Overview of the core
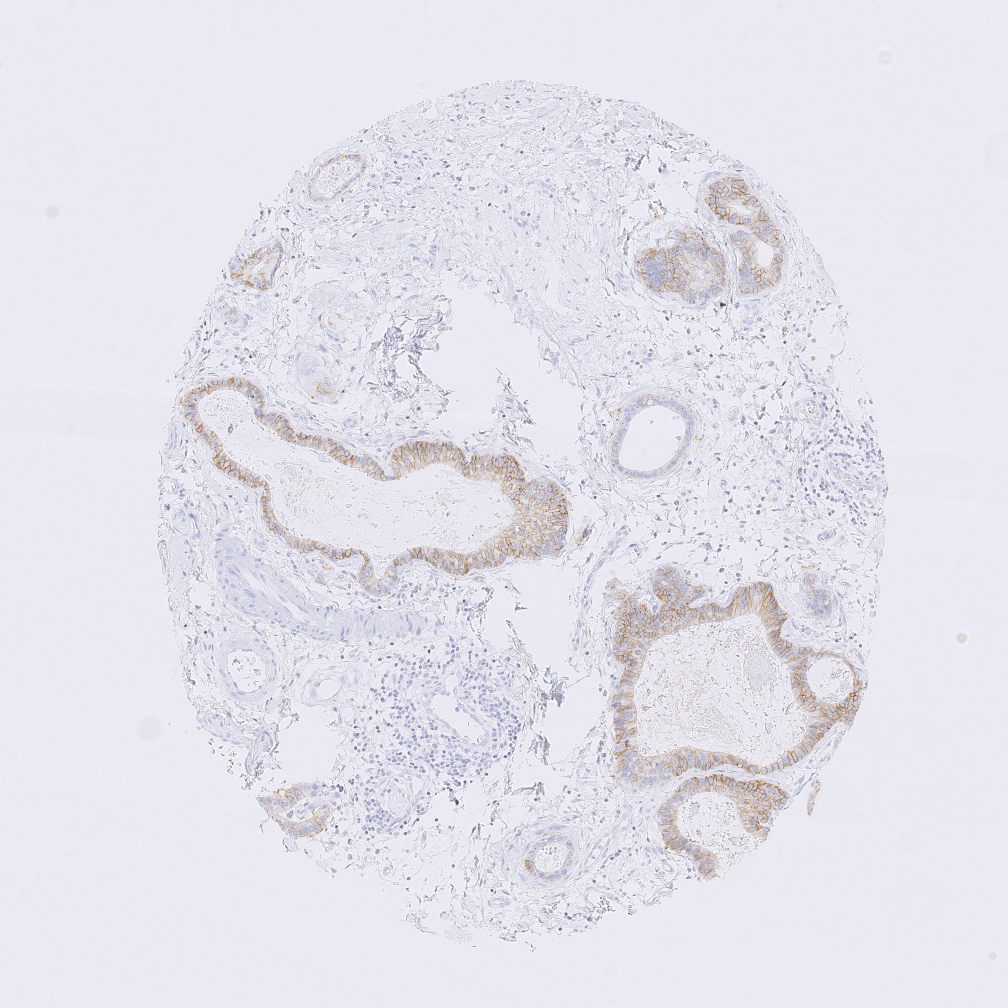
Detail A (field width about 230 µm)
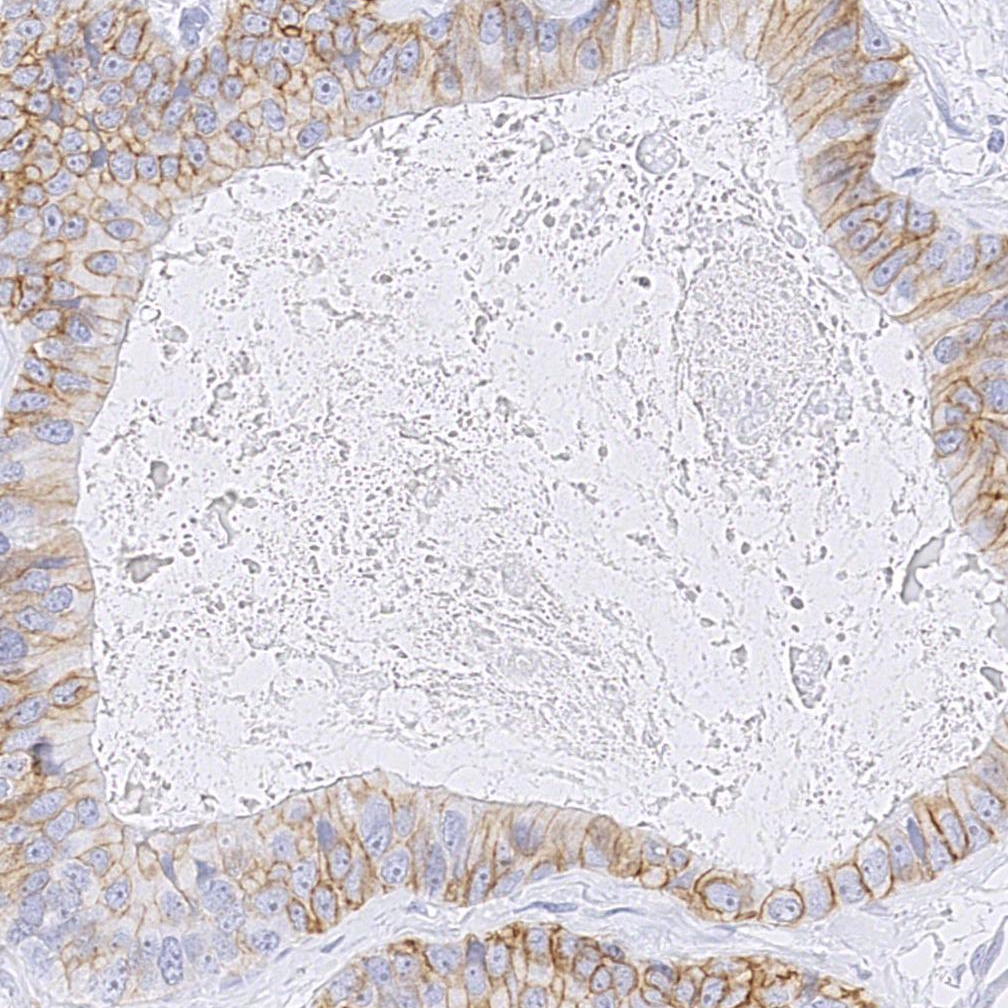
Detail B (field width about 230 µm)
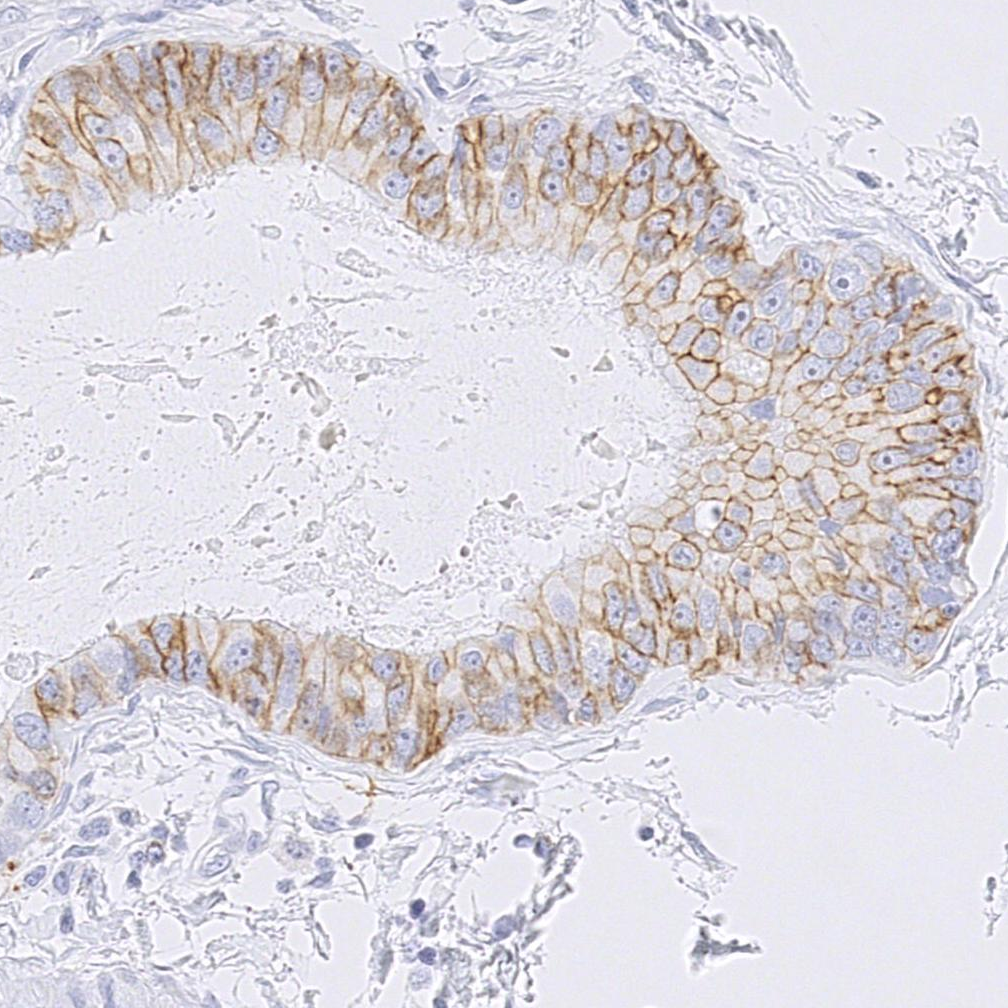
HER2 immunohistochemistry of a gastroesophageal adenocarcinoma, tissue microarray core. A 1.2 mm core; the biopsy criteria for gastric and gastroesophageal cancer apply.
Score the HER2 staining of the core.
HER2 score: 2+, equivocal. This score means a cluster of 5 or more tumor cells with weak to moderate membrane staining, complete, basolateral or lateral.
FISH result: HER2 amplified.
IHC 2+ with this result gives a final HER2 status of positive.